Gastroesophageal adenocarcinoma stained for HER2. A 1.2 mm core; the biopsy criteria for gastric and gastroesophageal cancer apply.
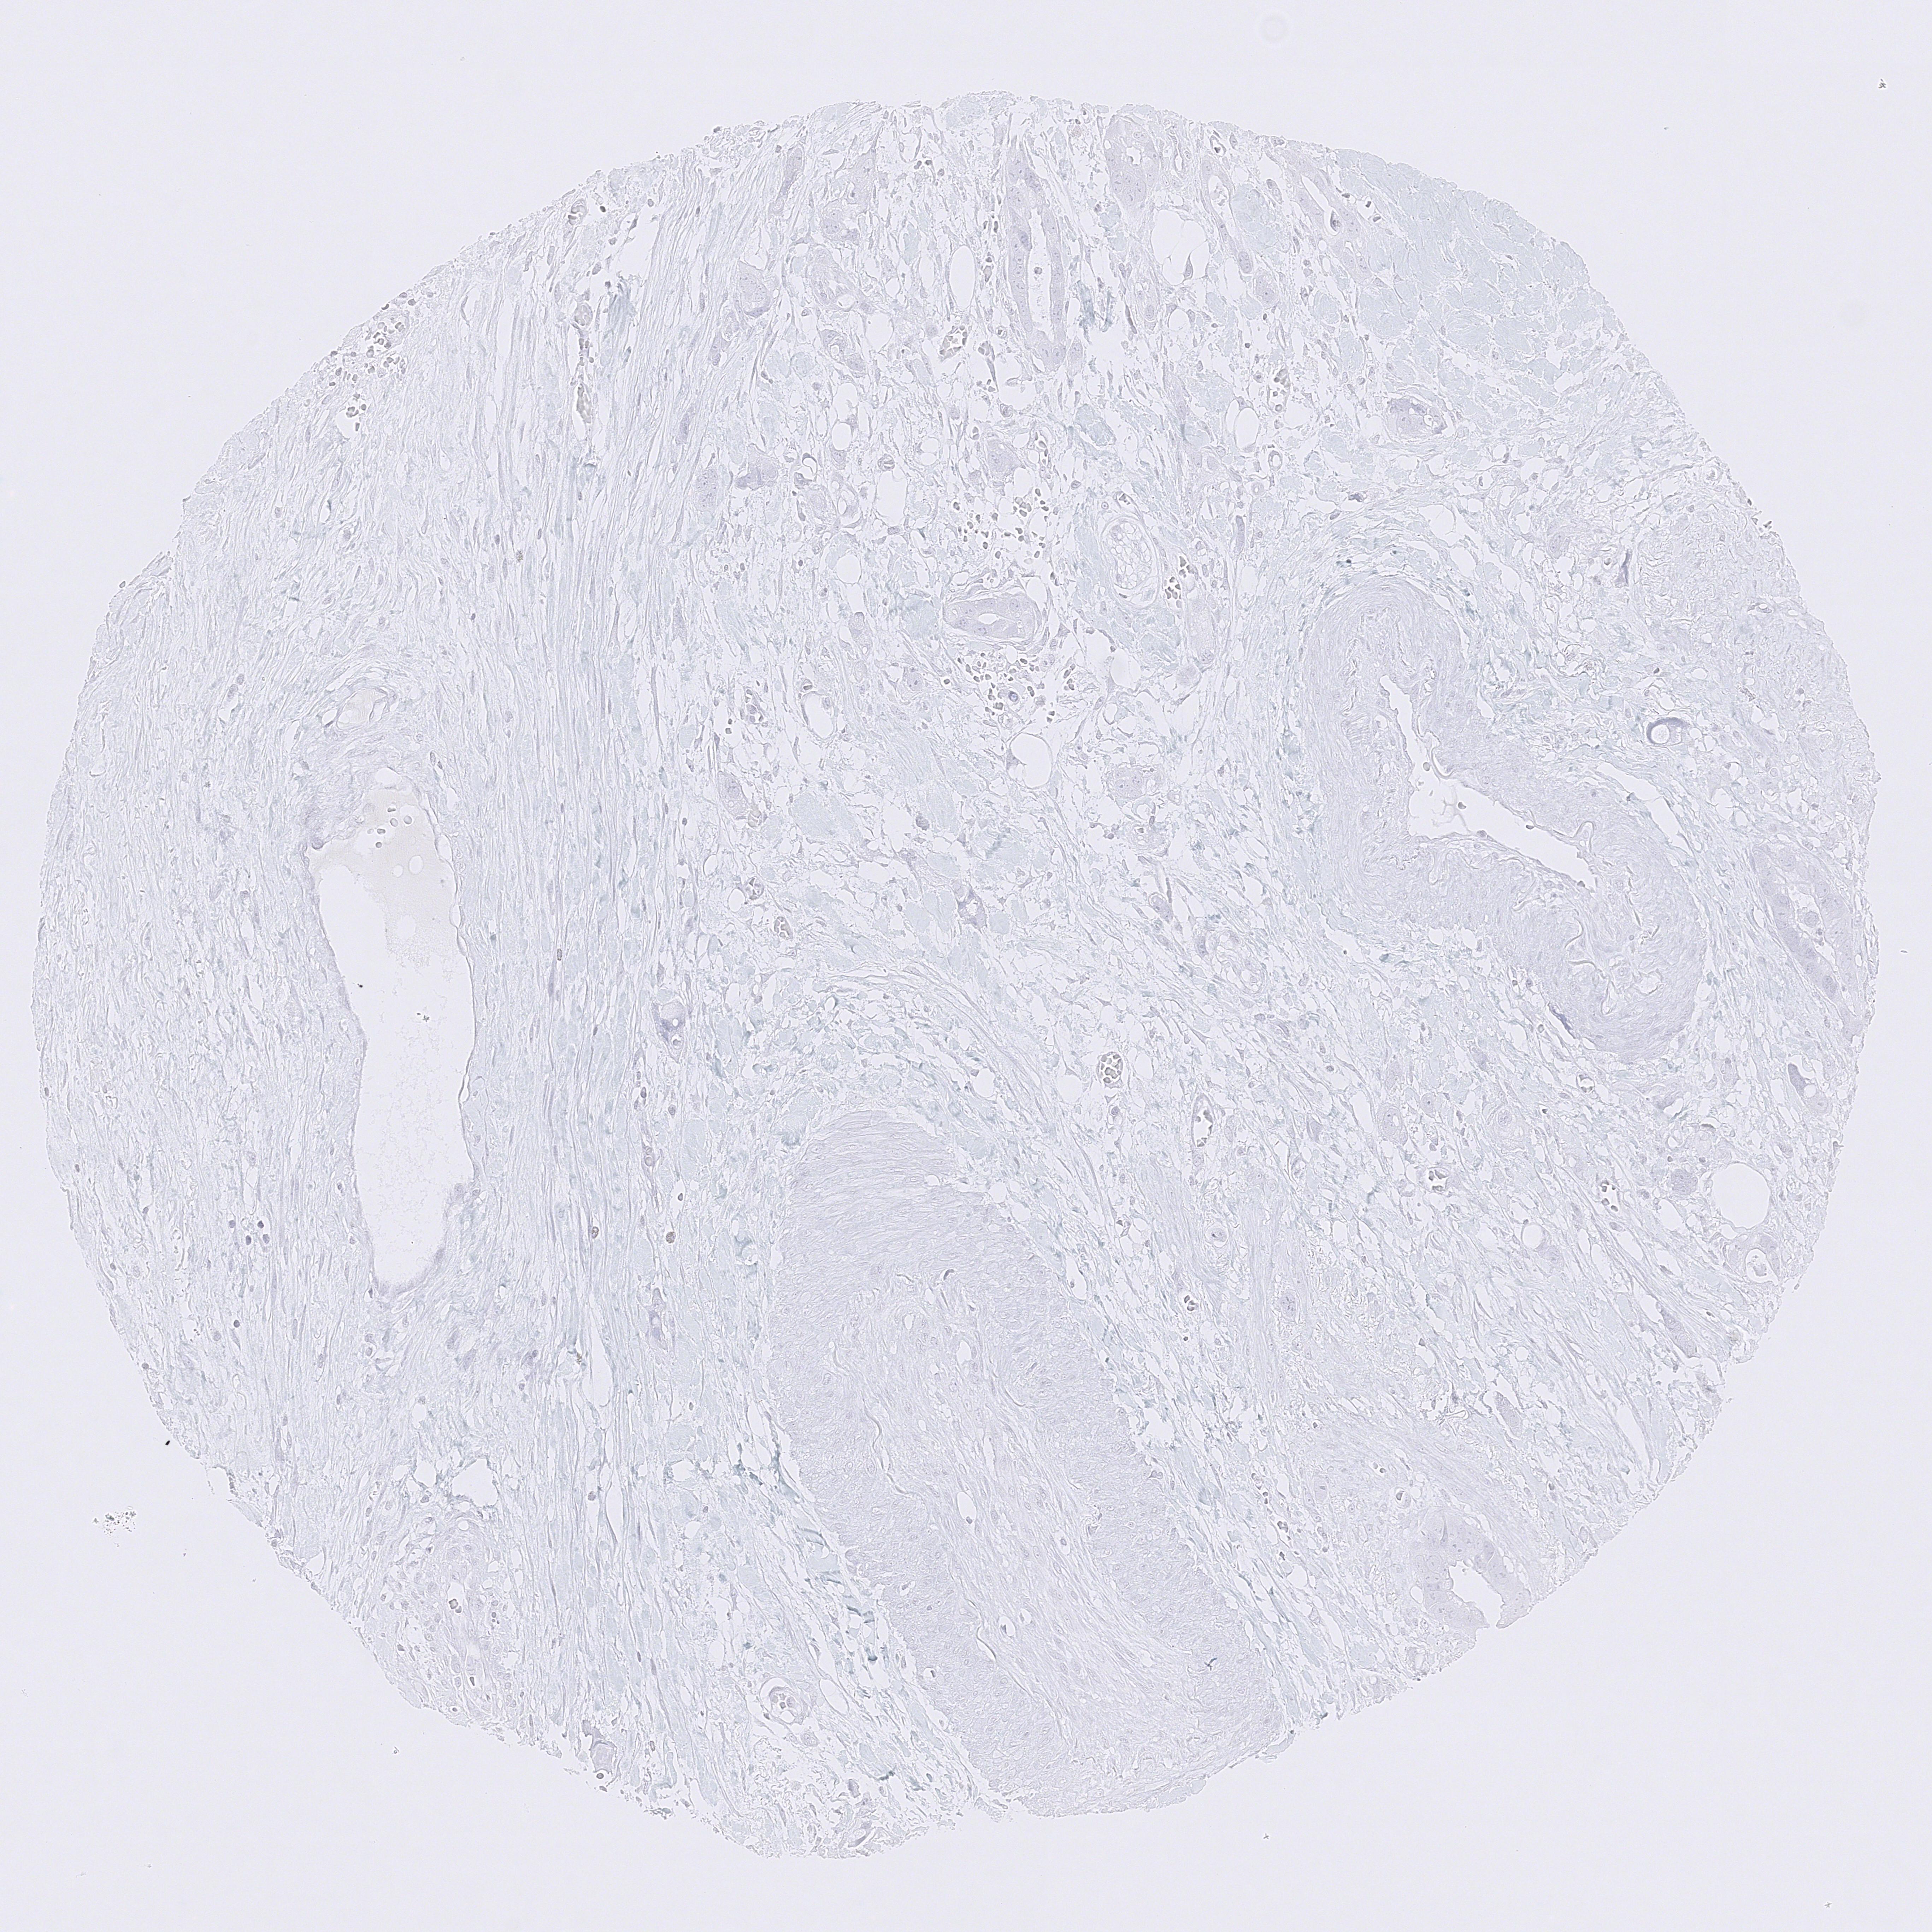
Negative for HER2 by immunohistochemistry (score 0).